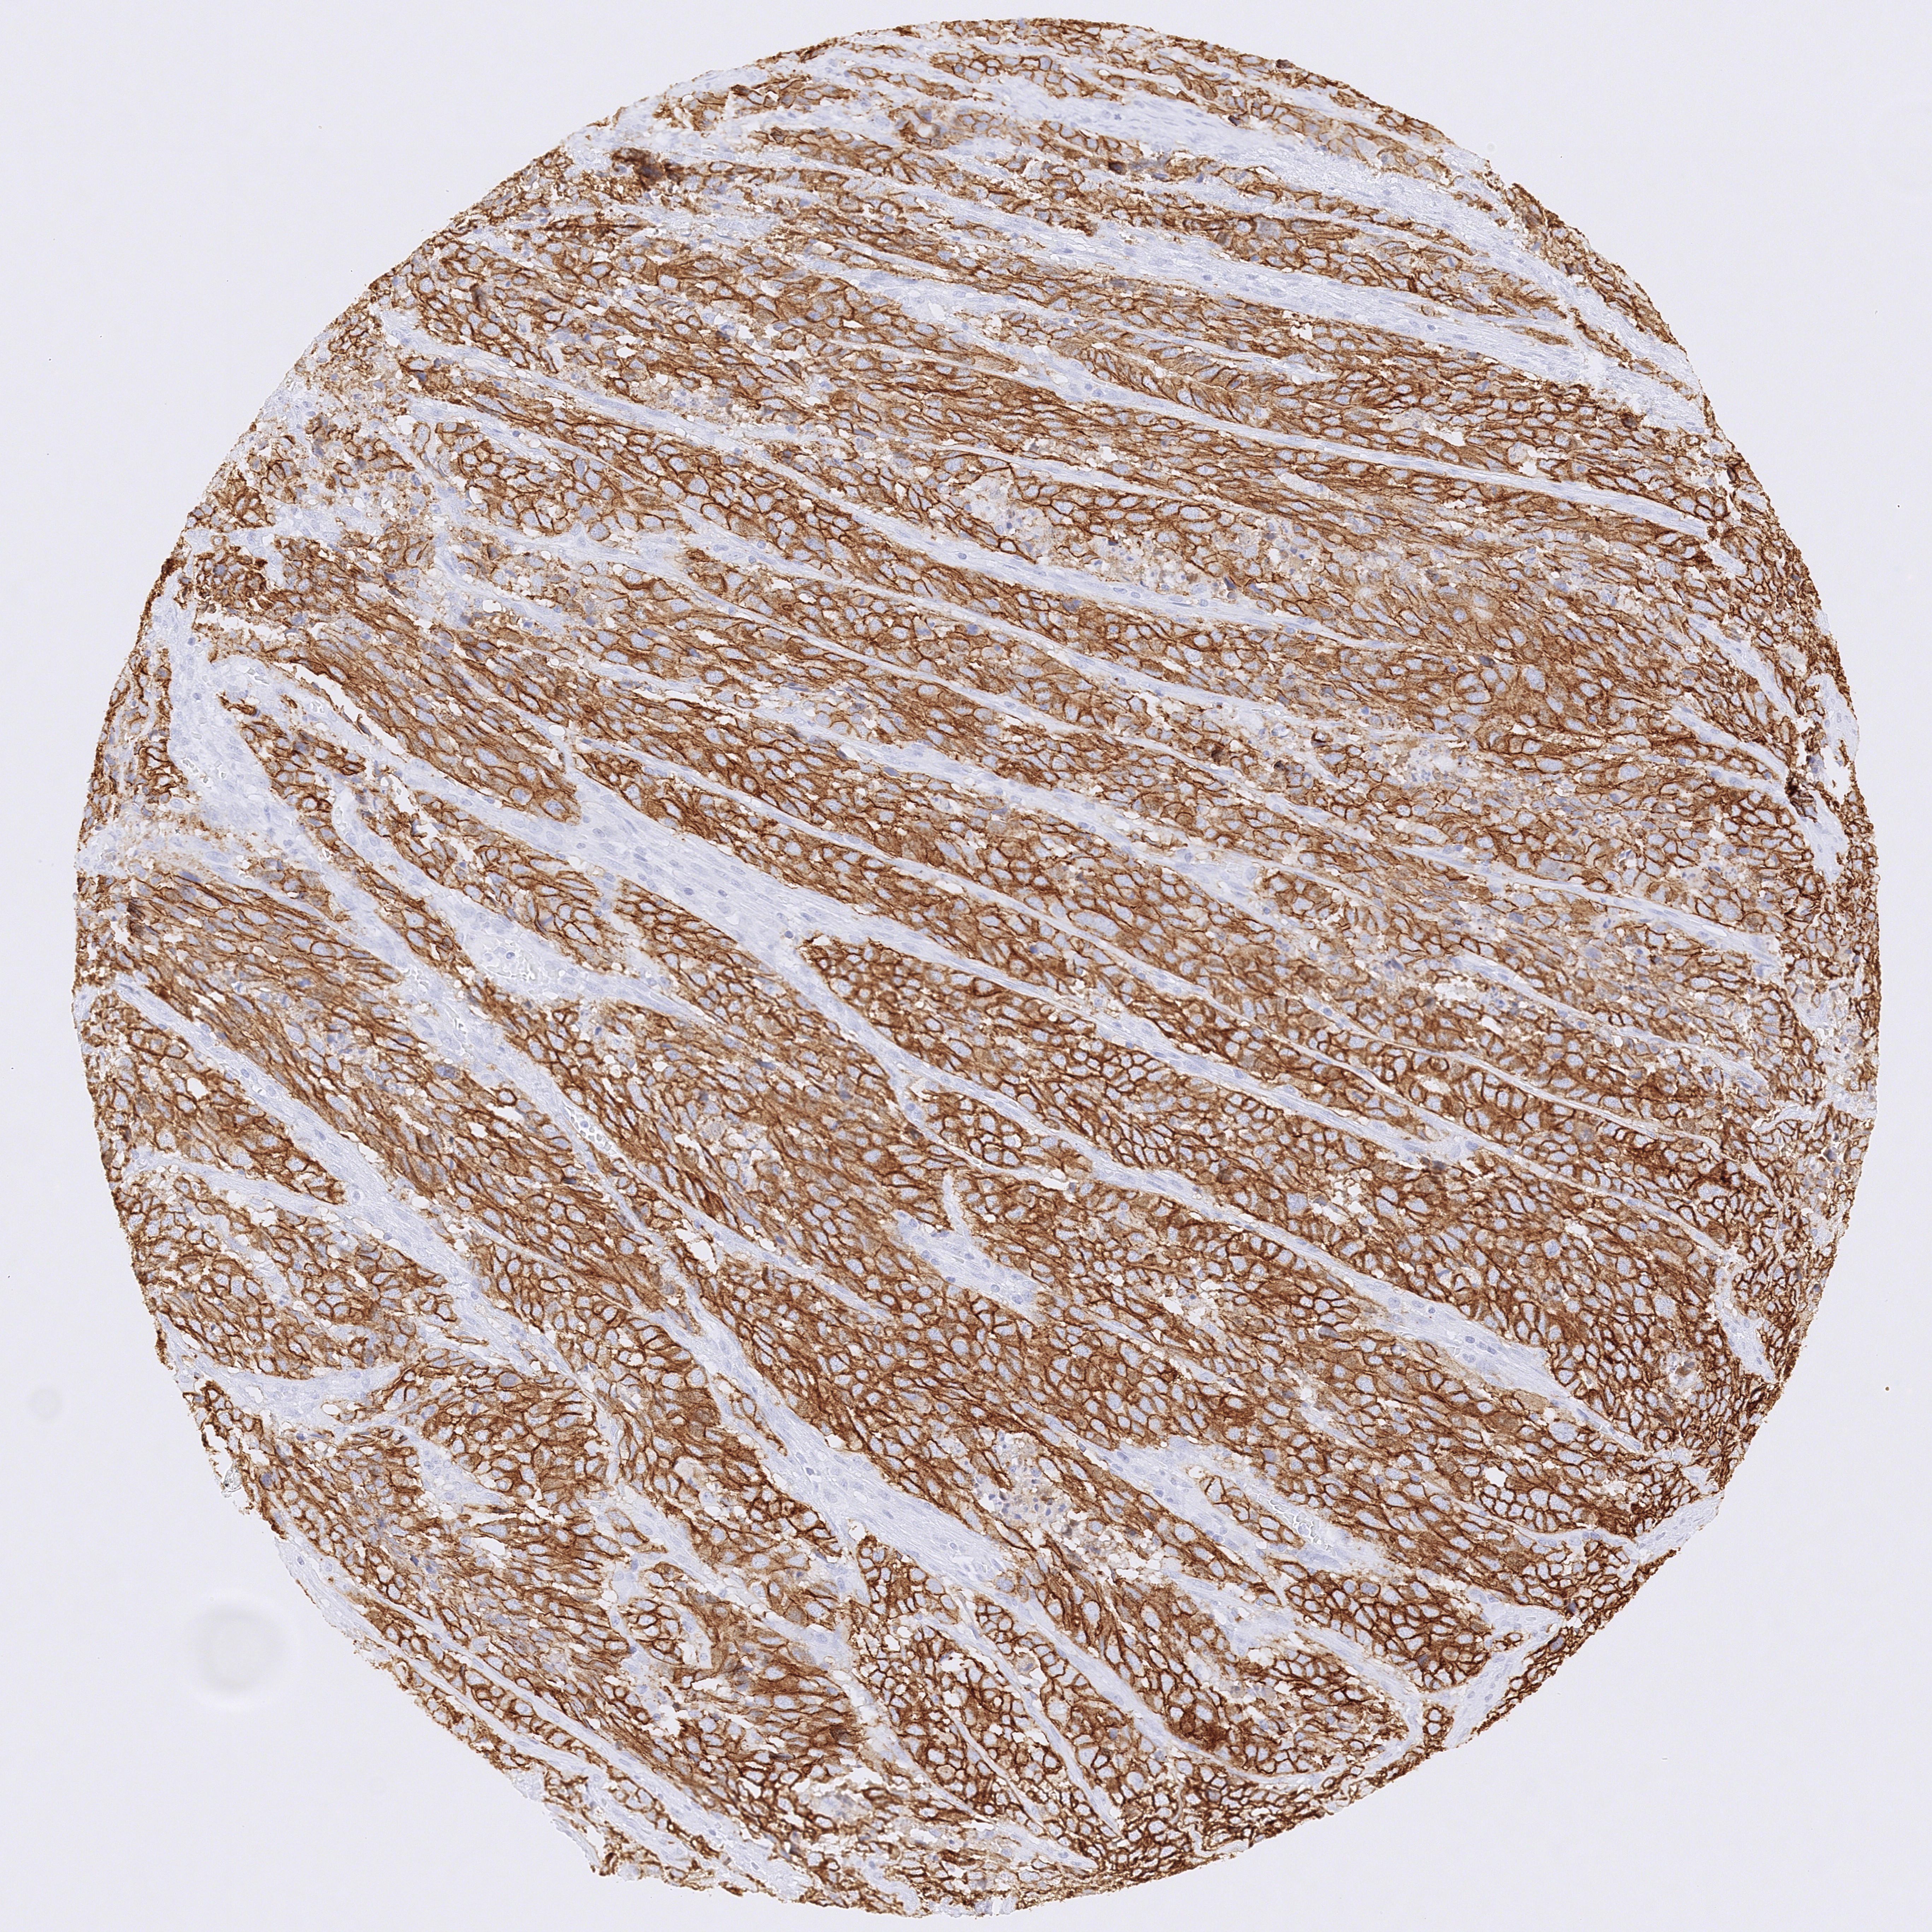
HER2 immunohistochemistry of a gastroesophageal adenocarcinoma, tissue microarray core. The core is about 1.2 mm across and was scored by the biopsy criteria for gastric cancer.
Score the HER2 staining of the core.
HER2 score 3+, defined as a cluster of 5 or more tumor cells with strong membrane staining, complete, basolateral or lateral. The result is positive.